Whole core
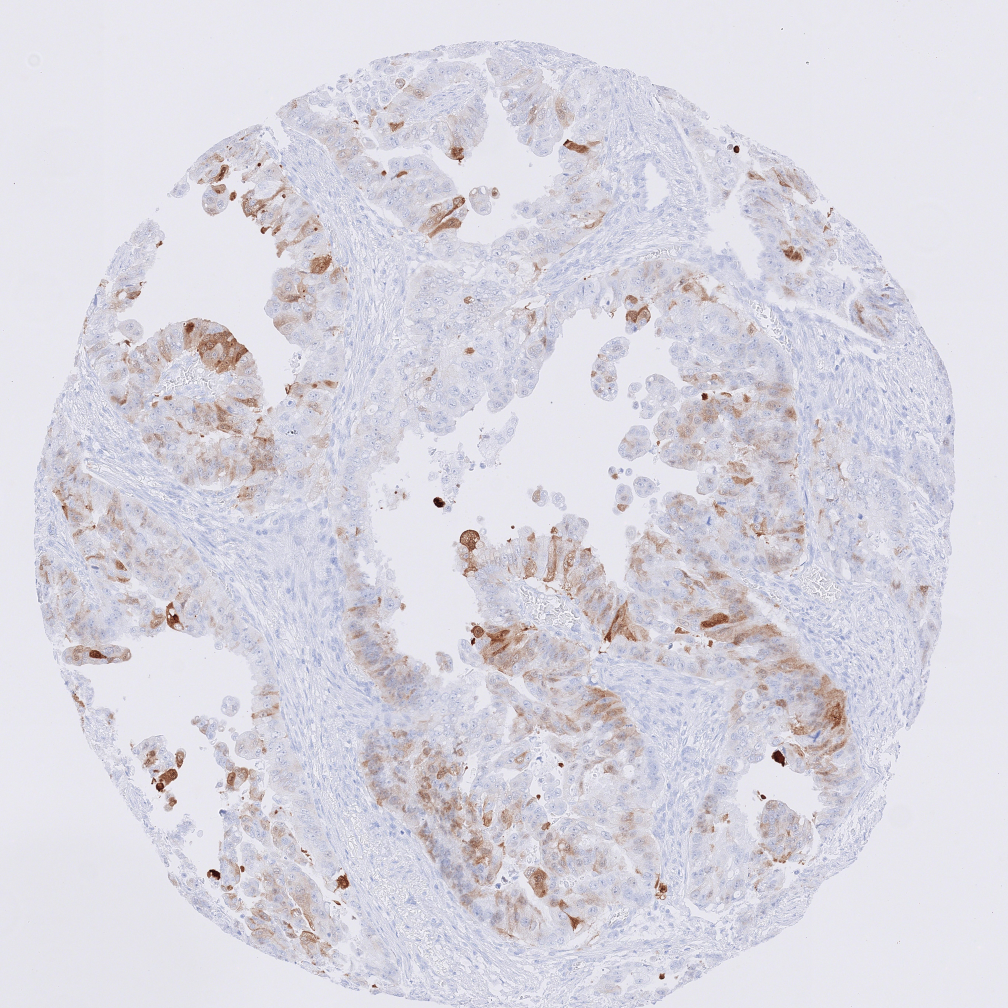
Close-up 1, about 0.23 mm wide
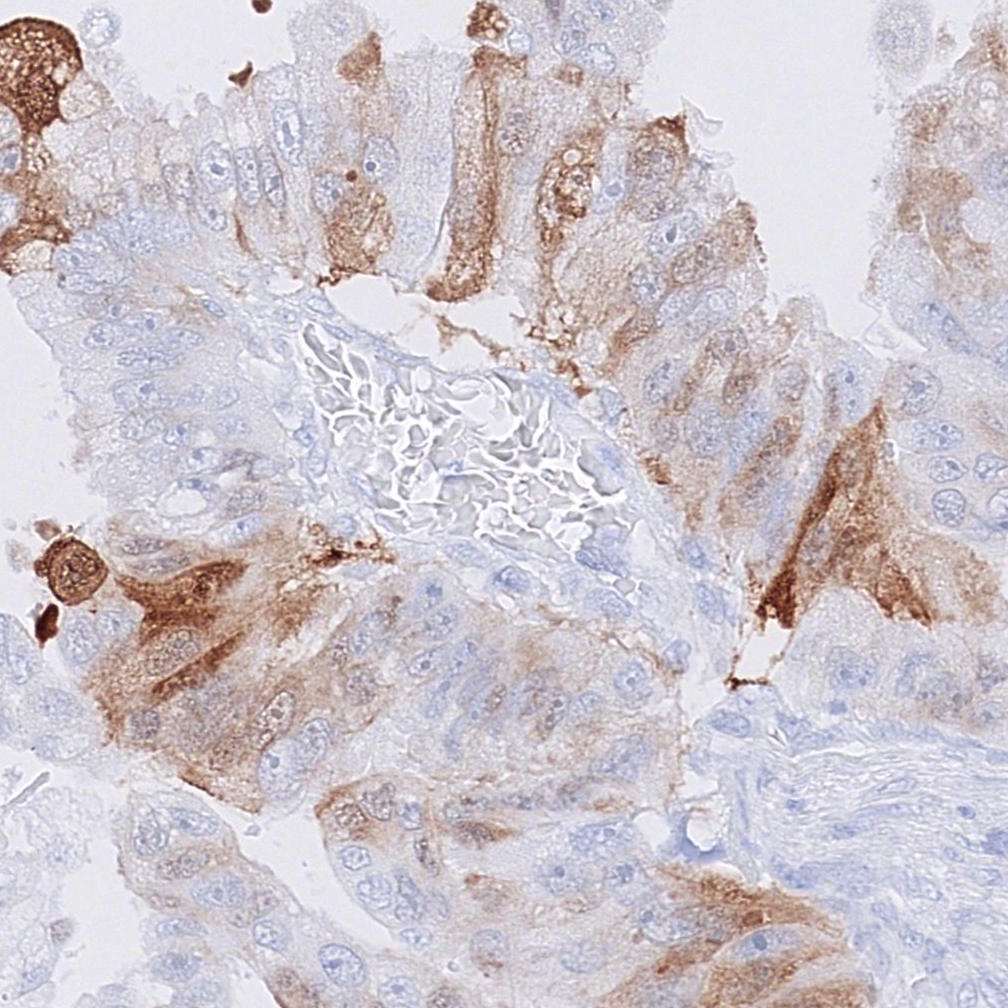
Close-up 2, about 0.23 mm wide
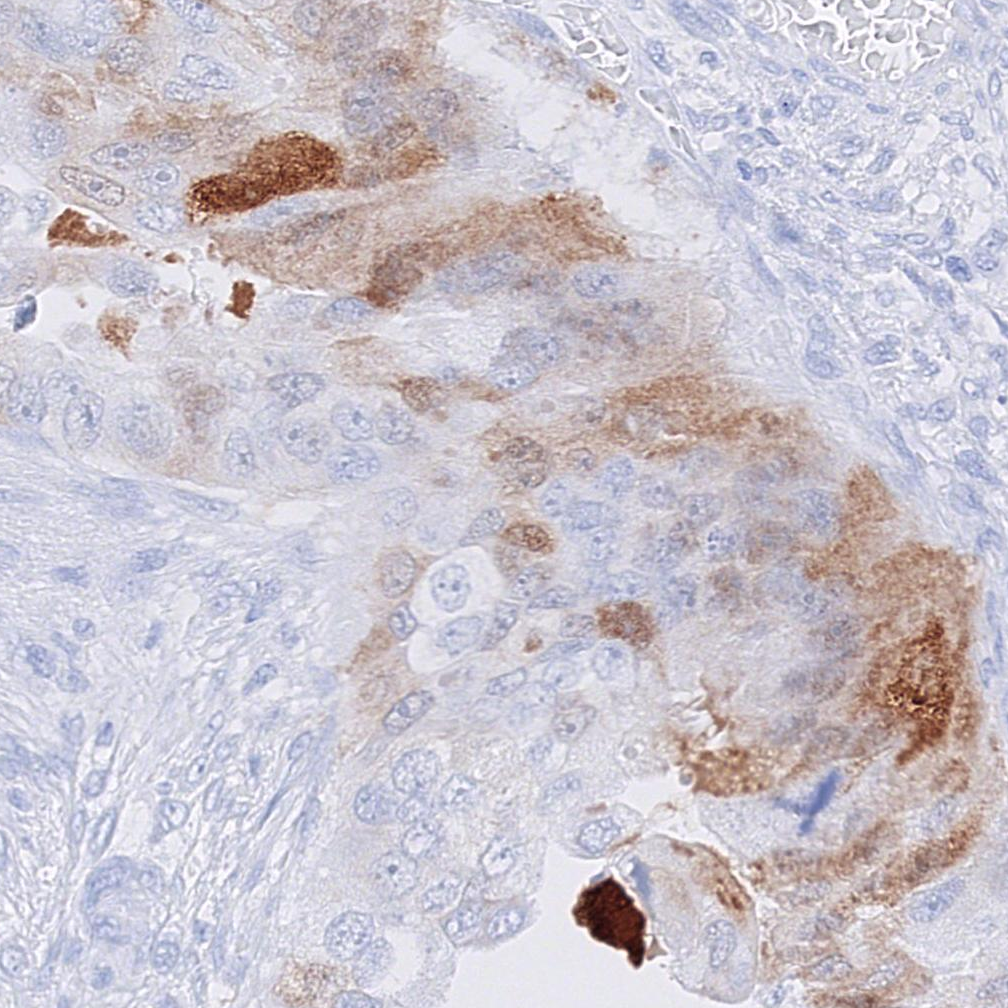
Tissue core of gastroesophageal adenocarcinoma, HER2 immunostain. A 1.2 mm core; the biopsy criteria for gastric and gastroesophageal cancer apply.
HER2 score: 1+
Interpretation: negative